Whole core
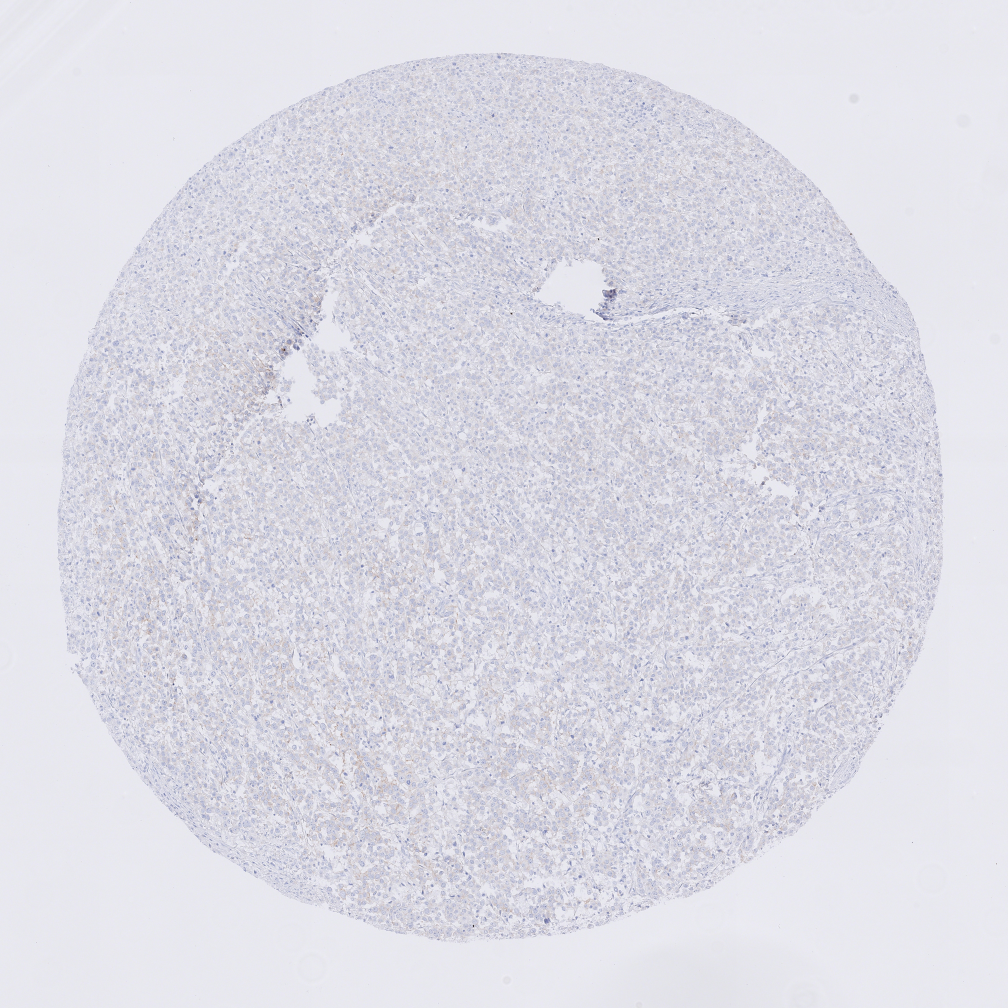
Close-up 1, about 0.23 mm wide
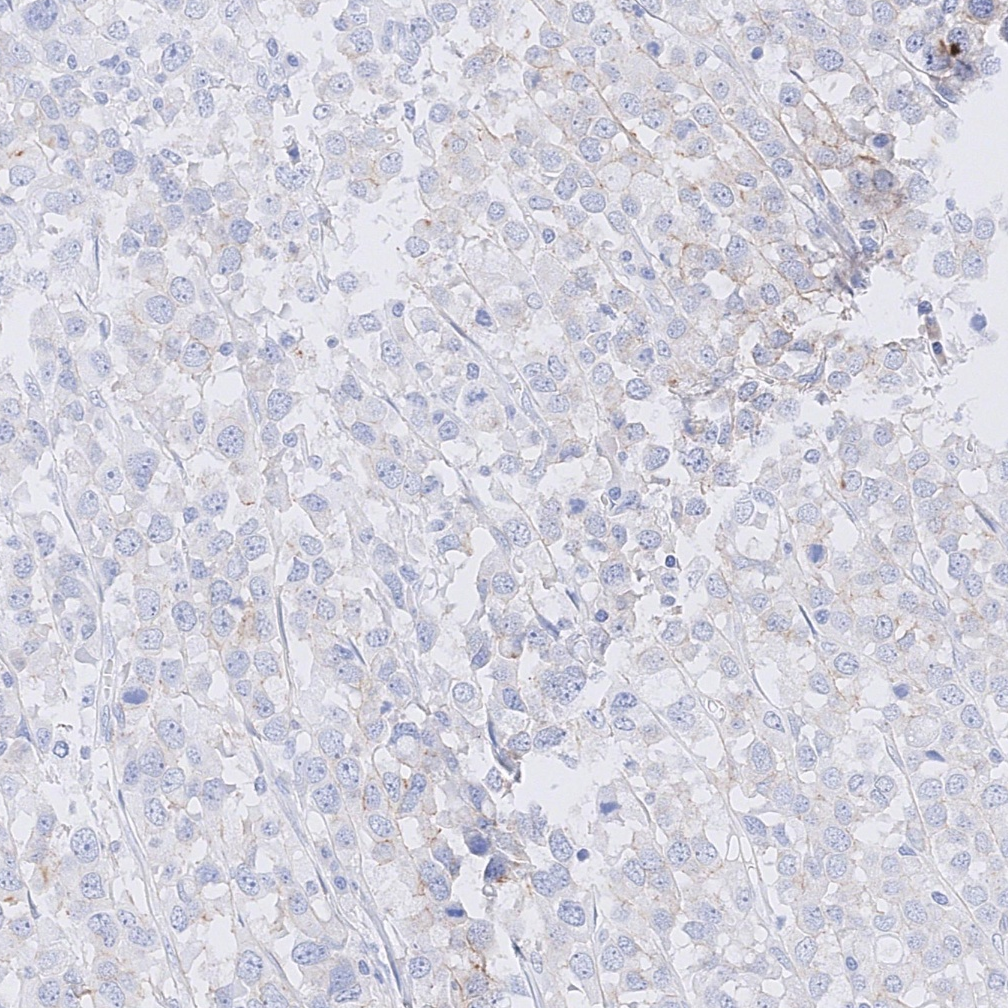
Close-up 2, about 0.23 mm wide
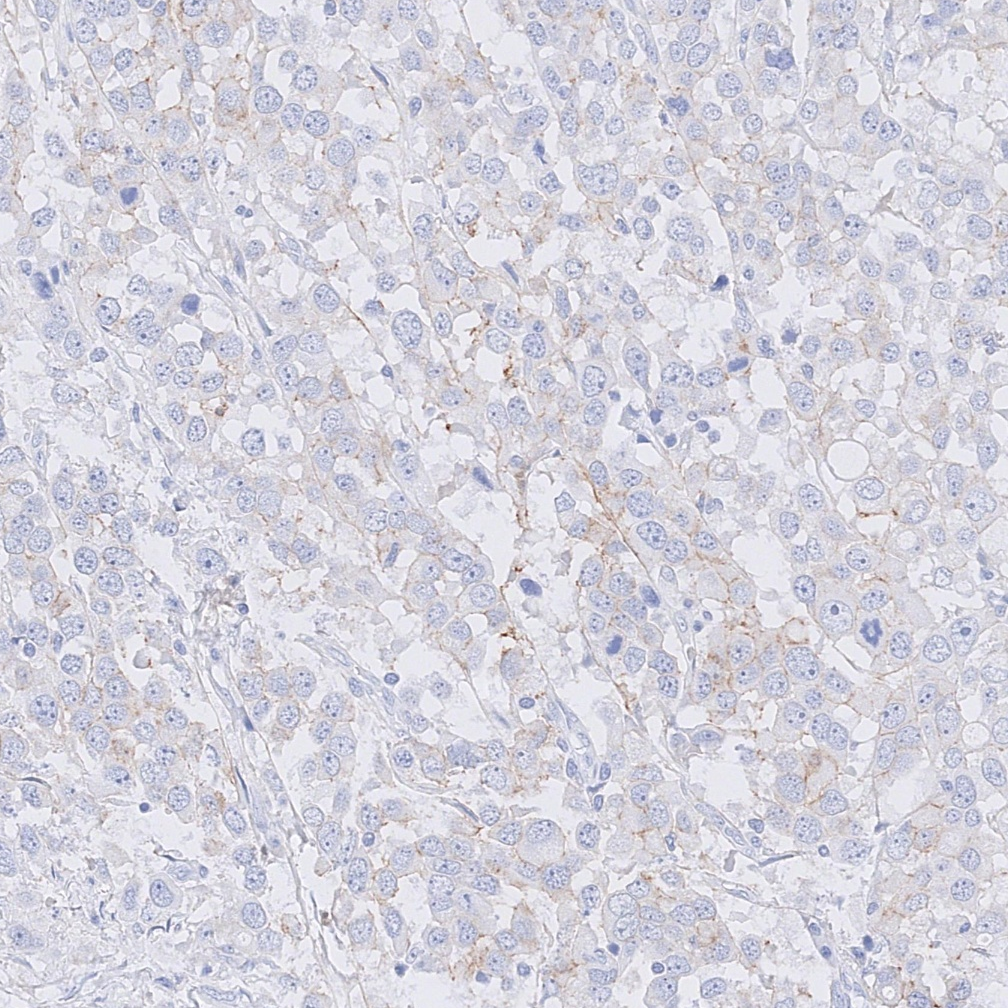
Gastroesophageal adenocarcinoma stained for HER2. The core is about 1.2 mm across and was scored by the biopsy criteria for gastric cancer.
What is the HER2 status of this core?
HER2 status: negative.